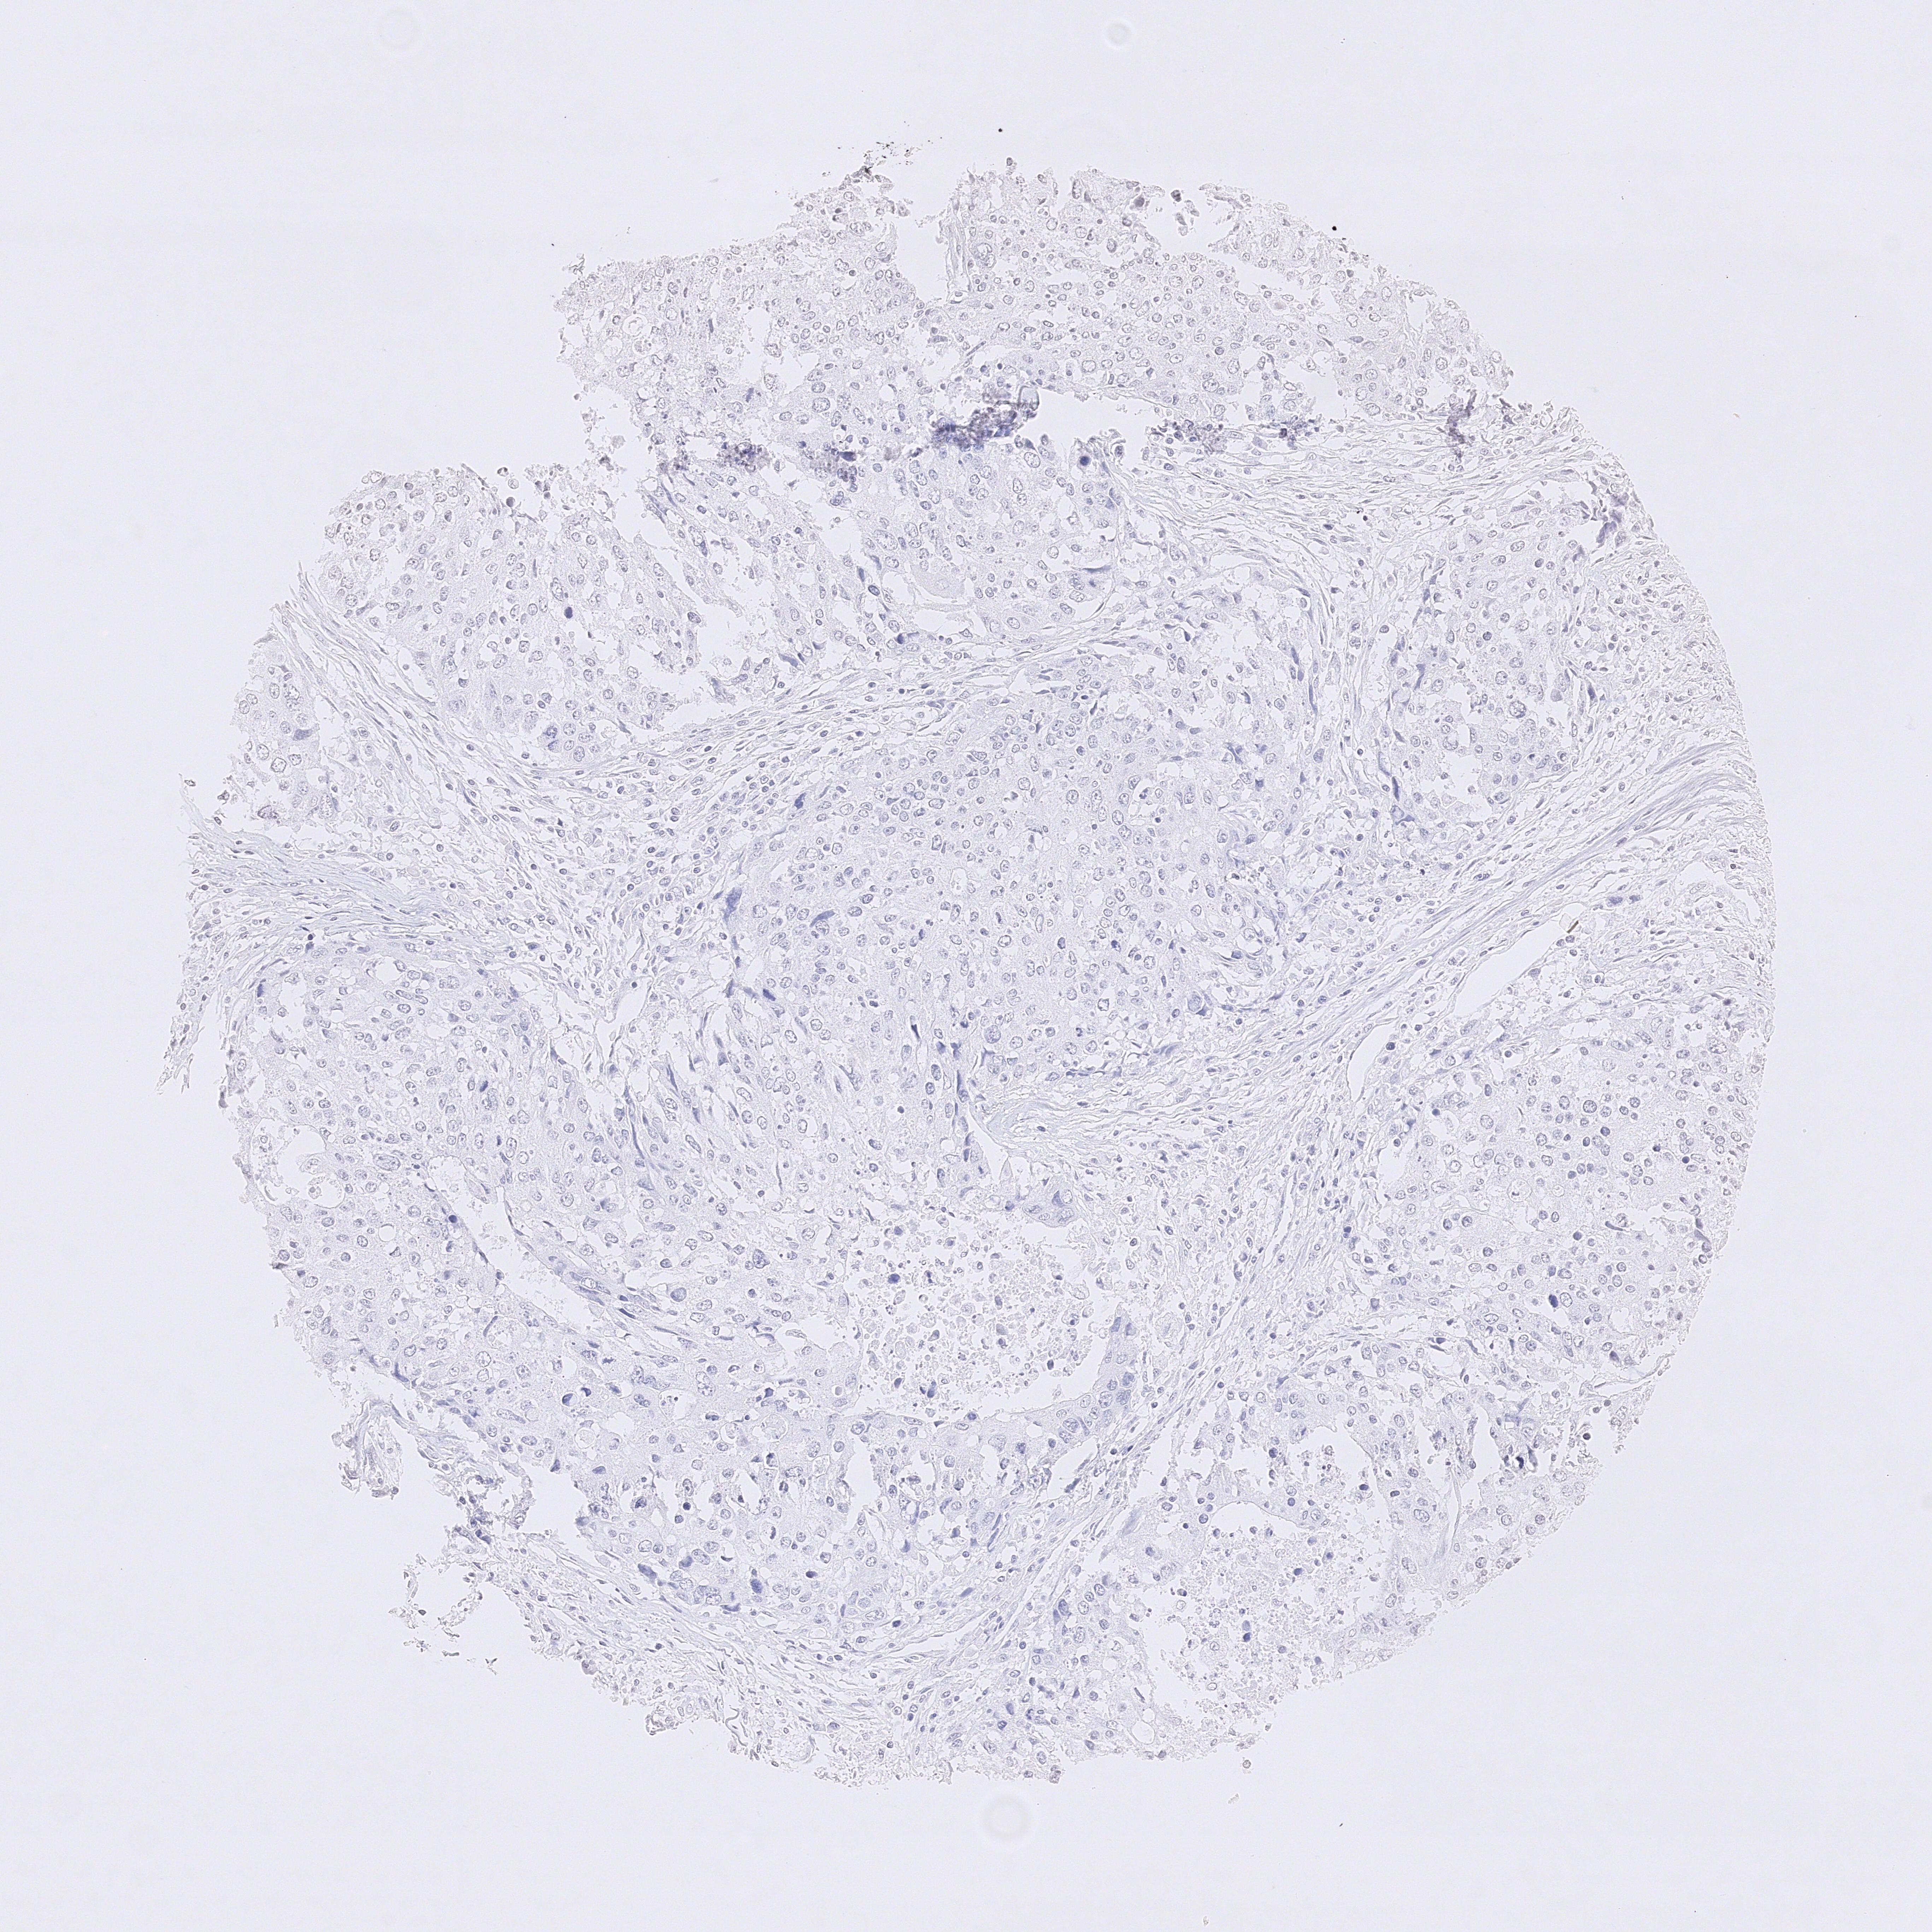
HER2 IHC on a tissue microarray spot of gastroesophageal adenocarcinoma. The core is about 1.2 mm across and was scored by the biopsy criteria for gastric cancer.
HER2 score: 0
Interpretation: negative